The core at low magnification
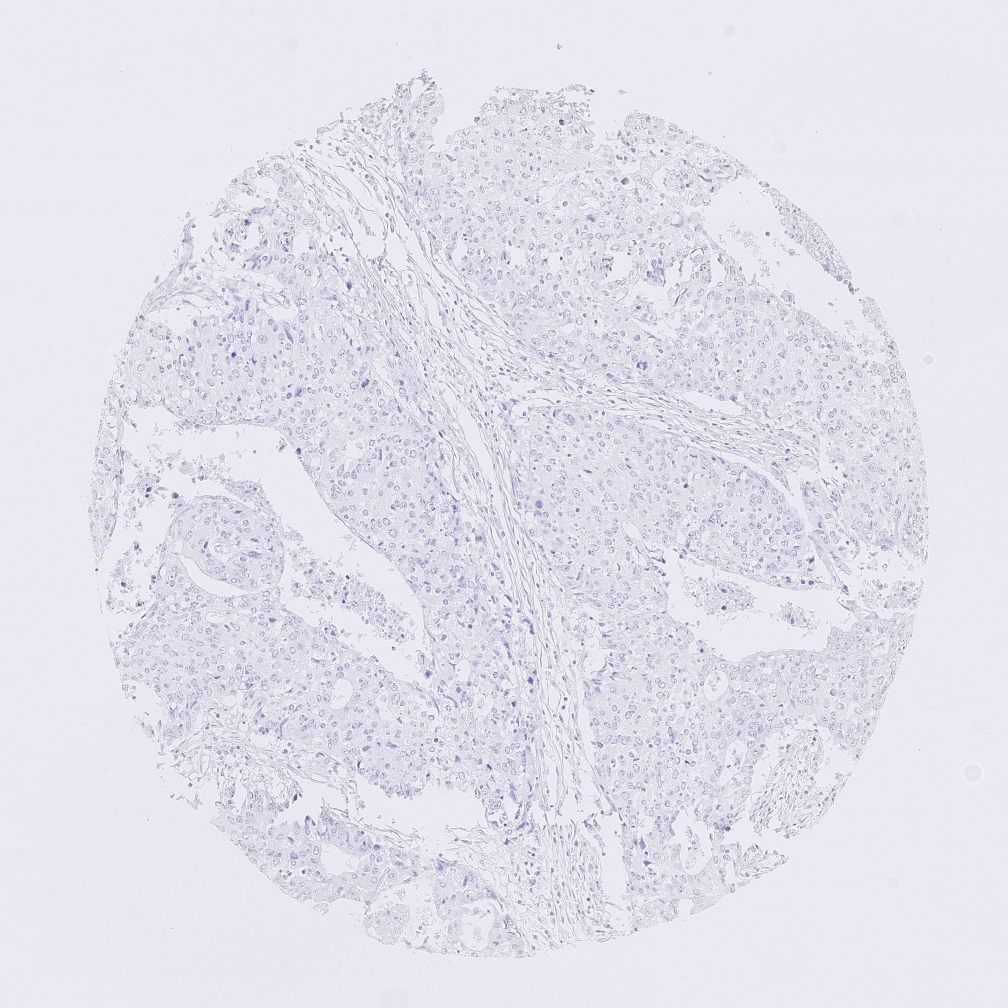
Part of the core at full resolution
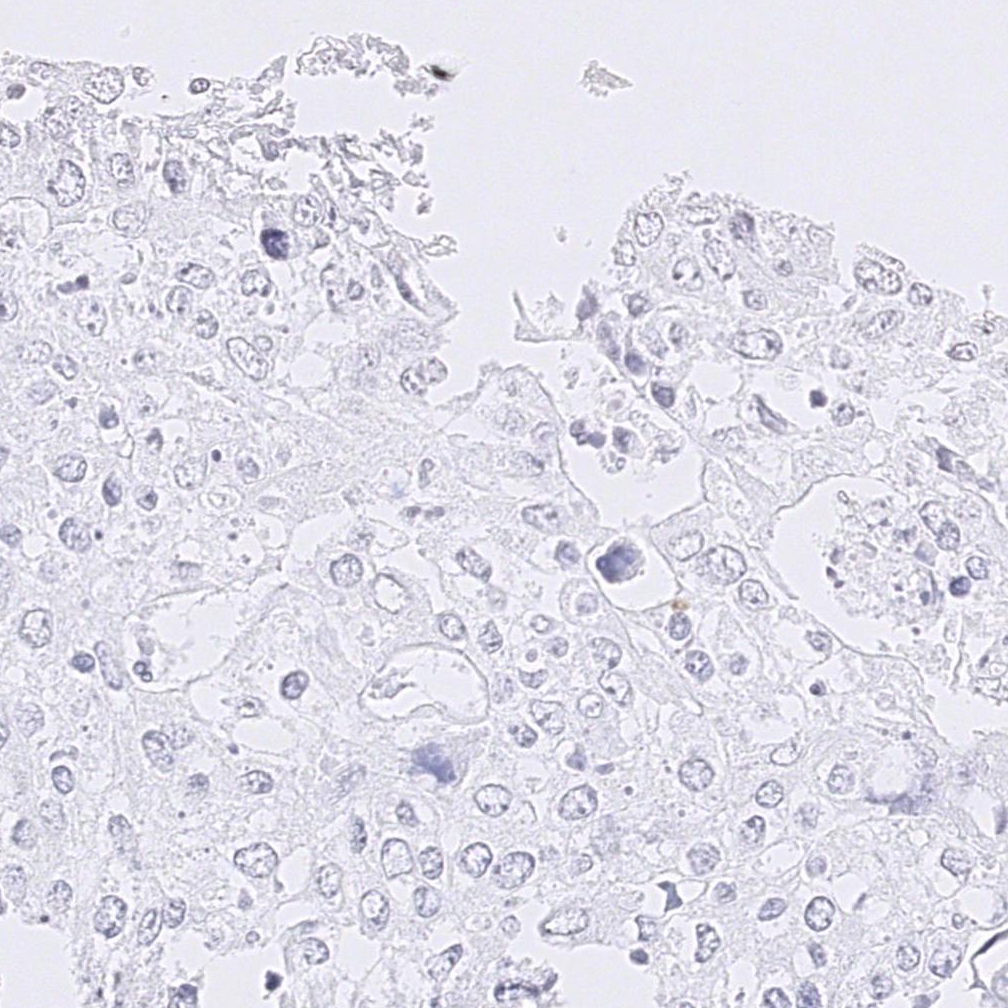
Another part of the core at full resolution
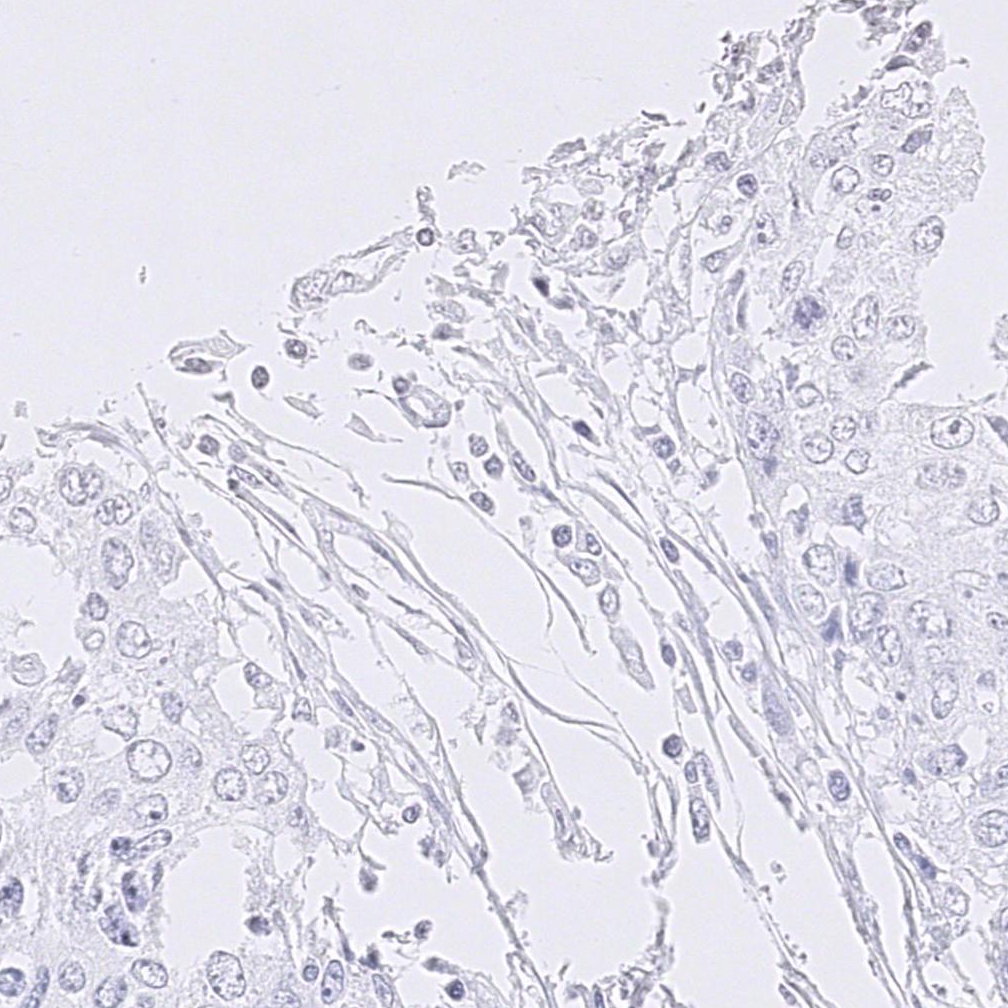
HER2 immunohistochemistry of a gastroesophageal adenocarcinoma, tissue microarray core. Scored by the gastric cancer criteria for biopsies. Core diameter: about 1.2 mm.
HER2 IHC score: 0, negative. This score means no group of 5 or more tumor cells with membrane staining.